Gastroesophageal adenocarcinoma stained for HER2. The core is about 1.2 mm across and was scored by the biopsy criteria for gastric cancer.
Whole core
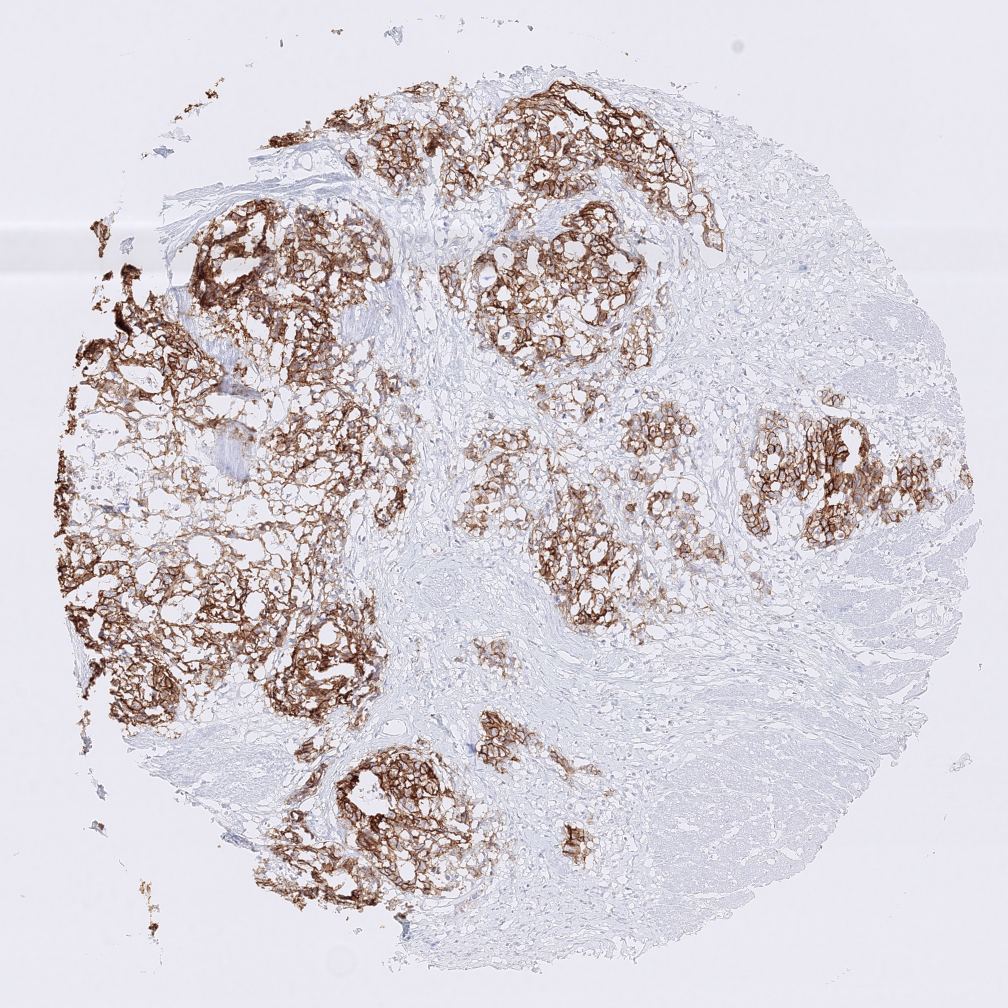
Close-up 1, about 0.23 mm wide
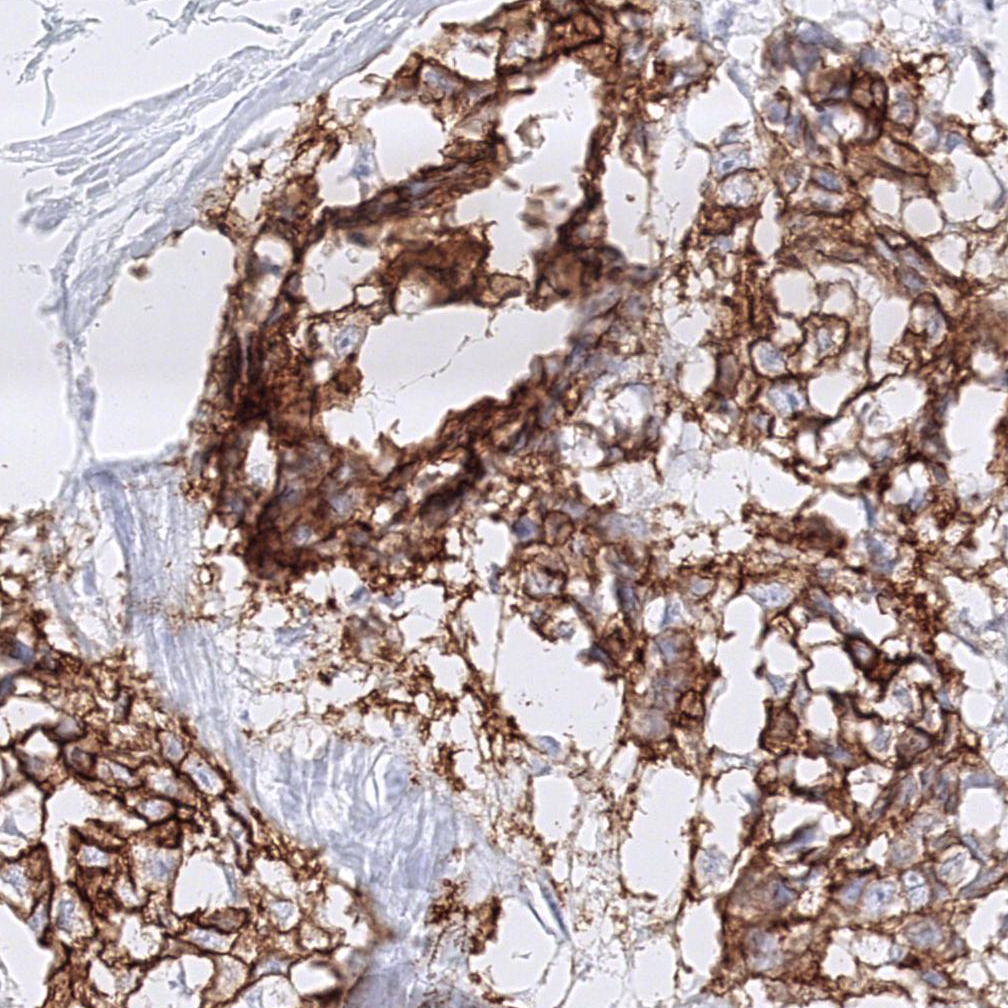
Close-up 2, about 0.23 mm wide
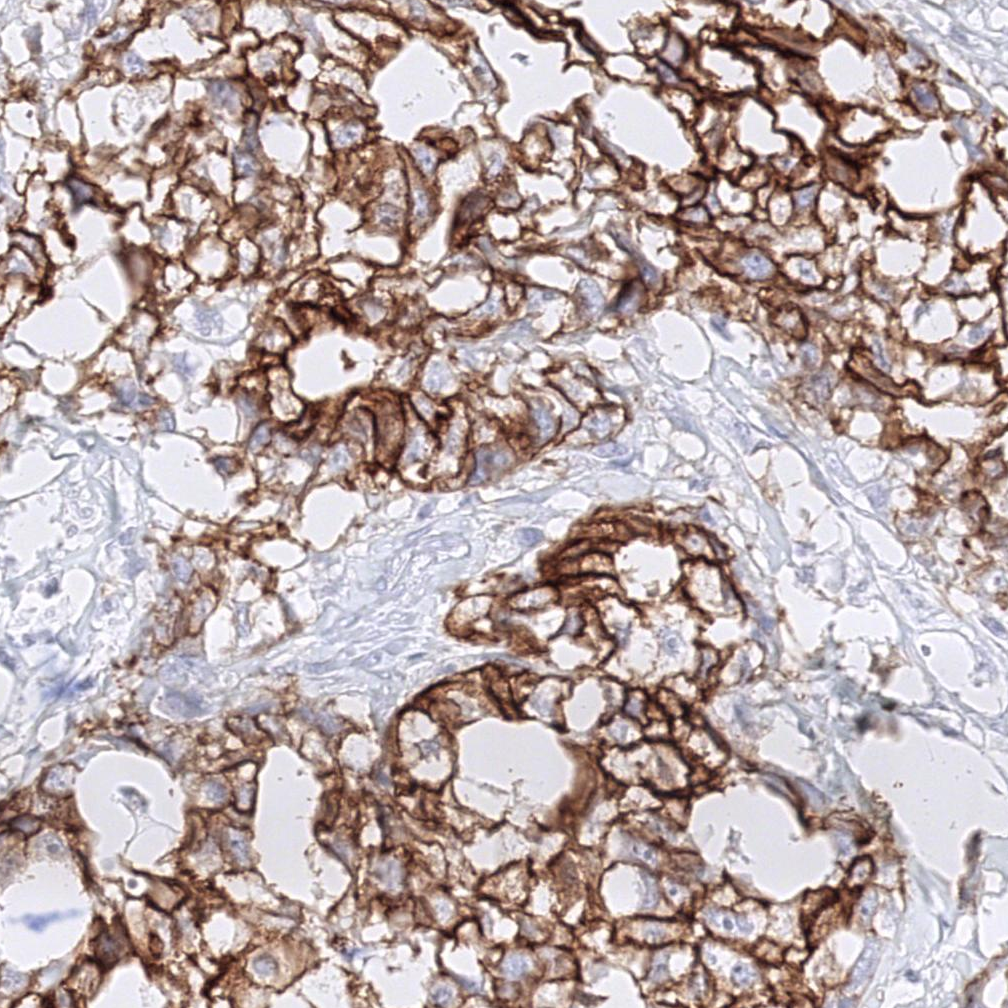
HER2 score: 3+, positive. This score means strong complete, basolateral or lateral membrane staining in a group of at least 5 tumor cells.